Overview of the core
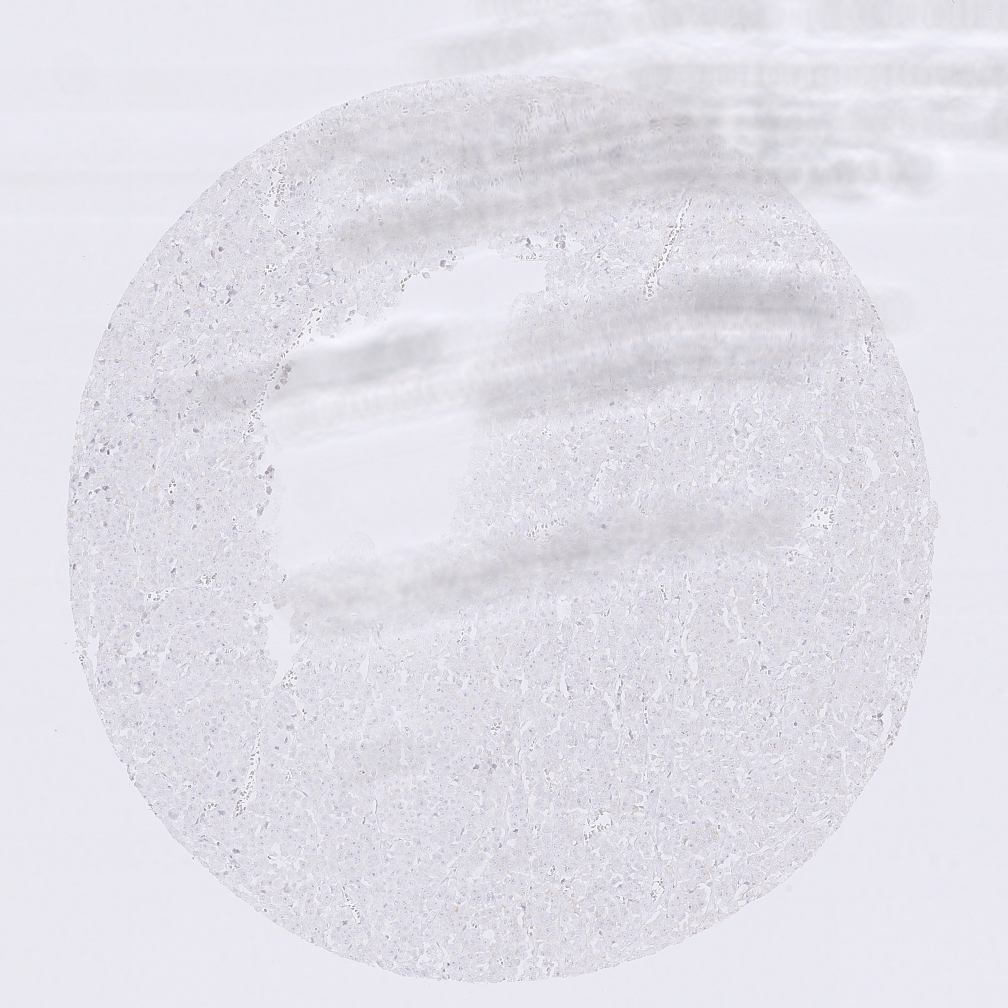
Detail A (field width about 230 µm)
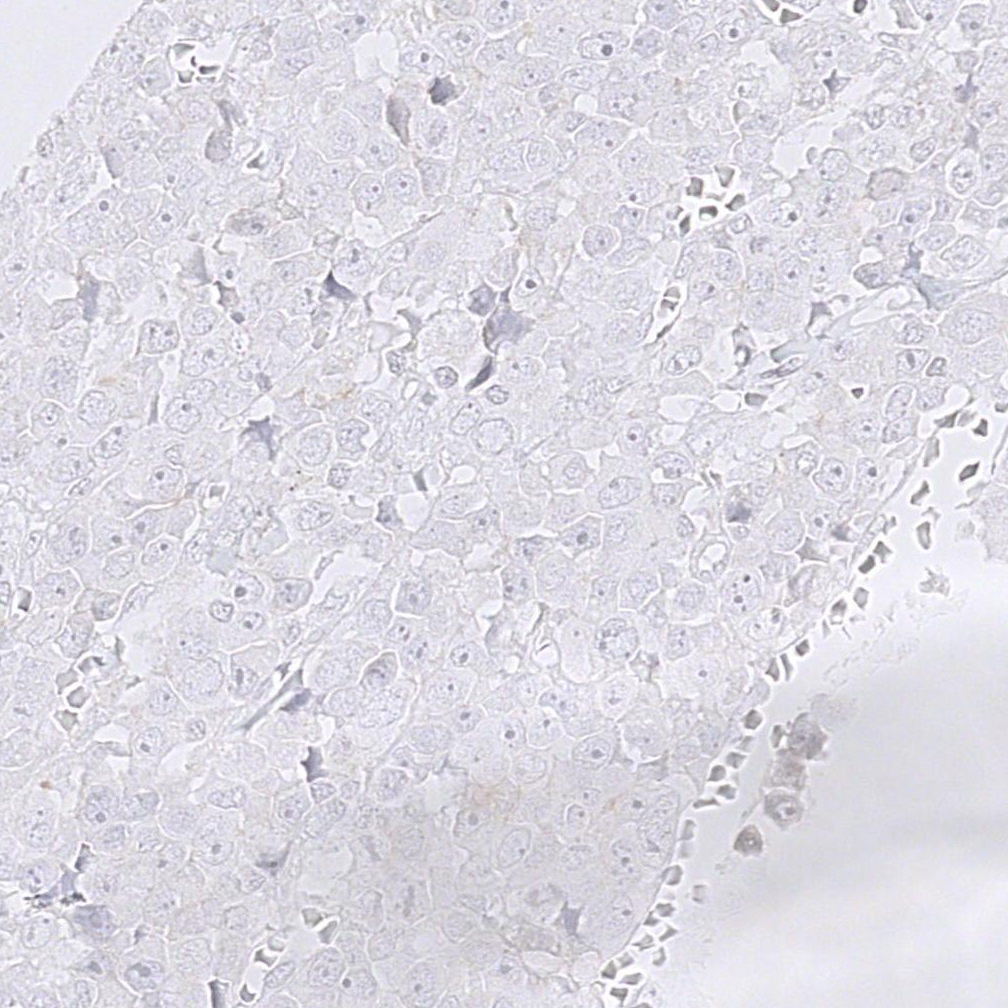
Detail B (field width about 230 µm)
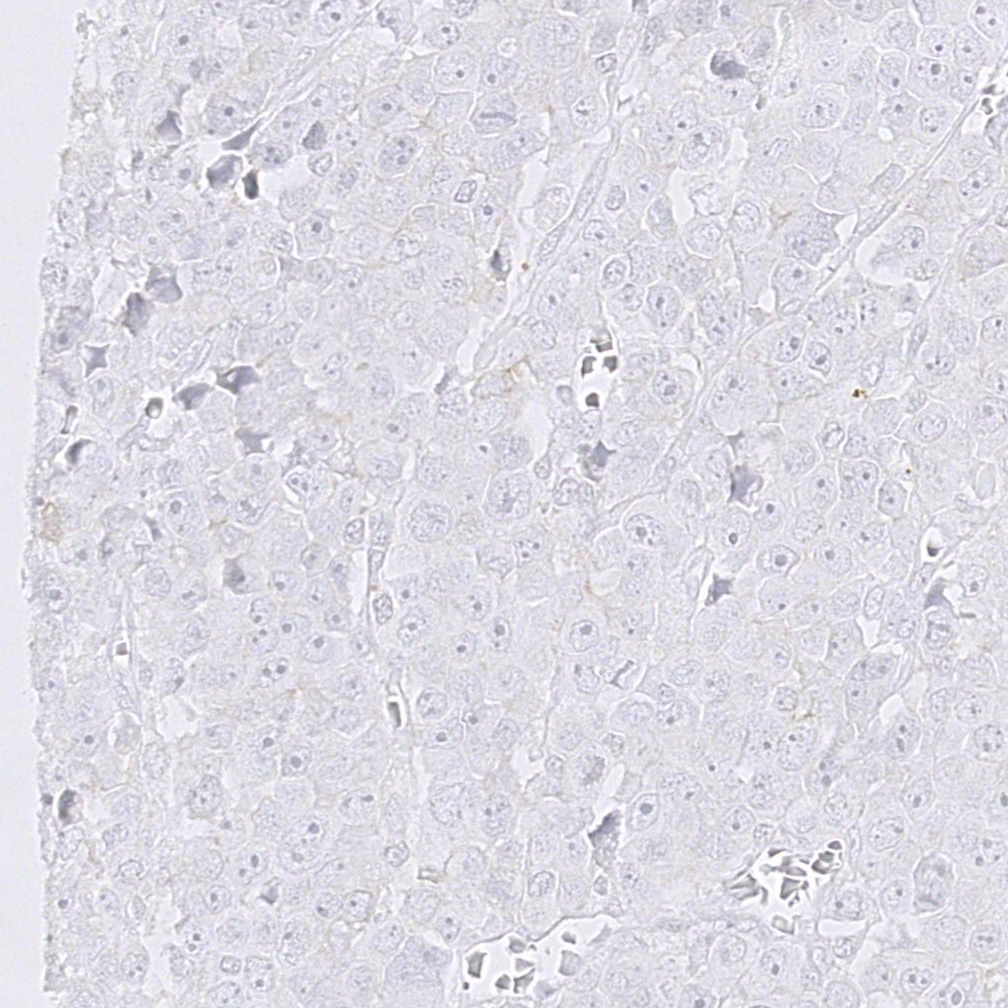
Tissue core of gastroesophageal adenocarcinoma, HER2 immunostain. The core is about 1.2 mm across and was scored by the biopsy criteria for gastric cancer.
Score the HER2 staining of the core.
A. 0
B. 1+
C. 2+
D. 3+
A. 0